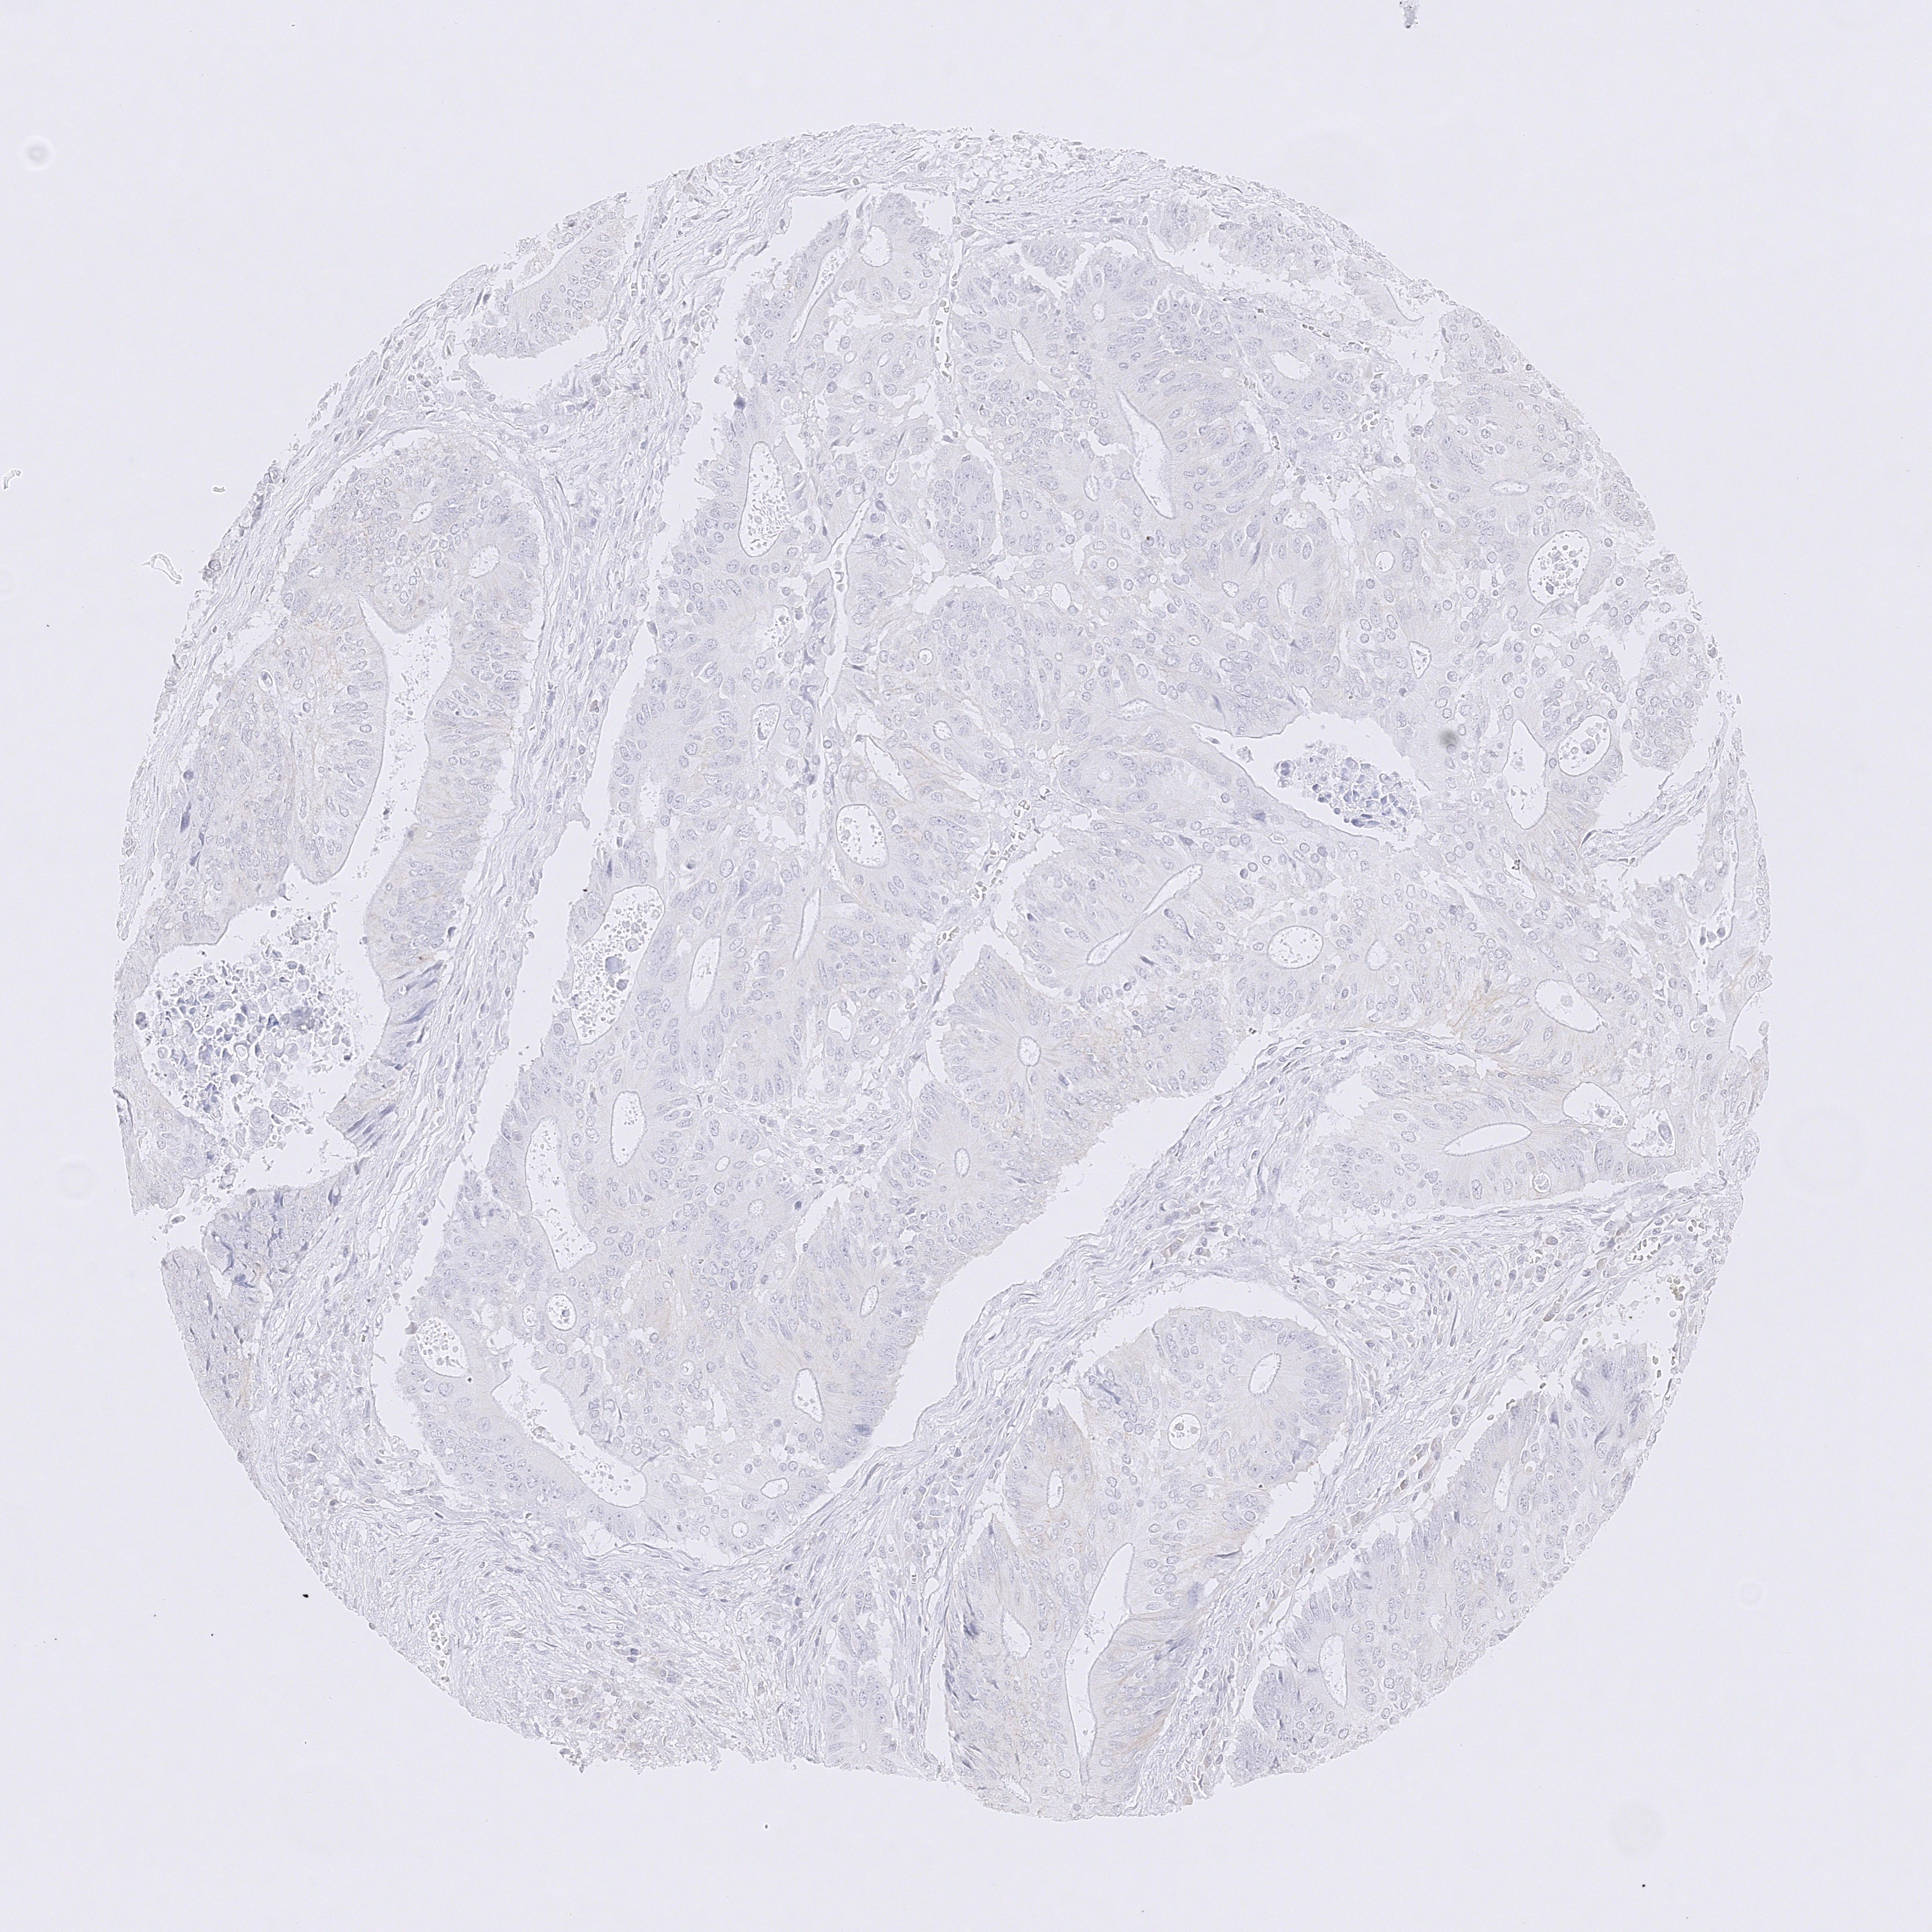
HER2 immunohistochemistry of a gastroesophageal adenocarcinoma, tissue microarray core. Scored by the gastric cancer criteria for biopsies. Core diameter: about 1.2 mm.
HER2 IHC score: 0
Interpretation: negative